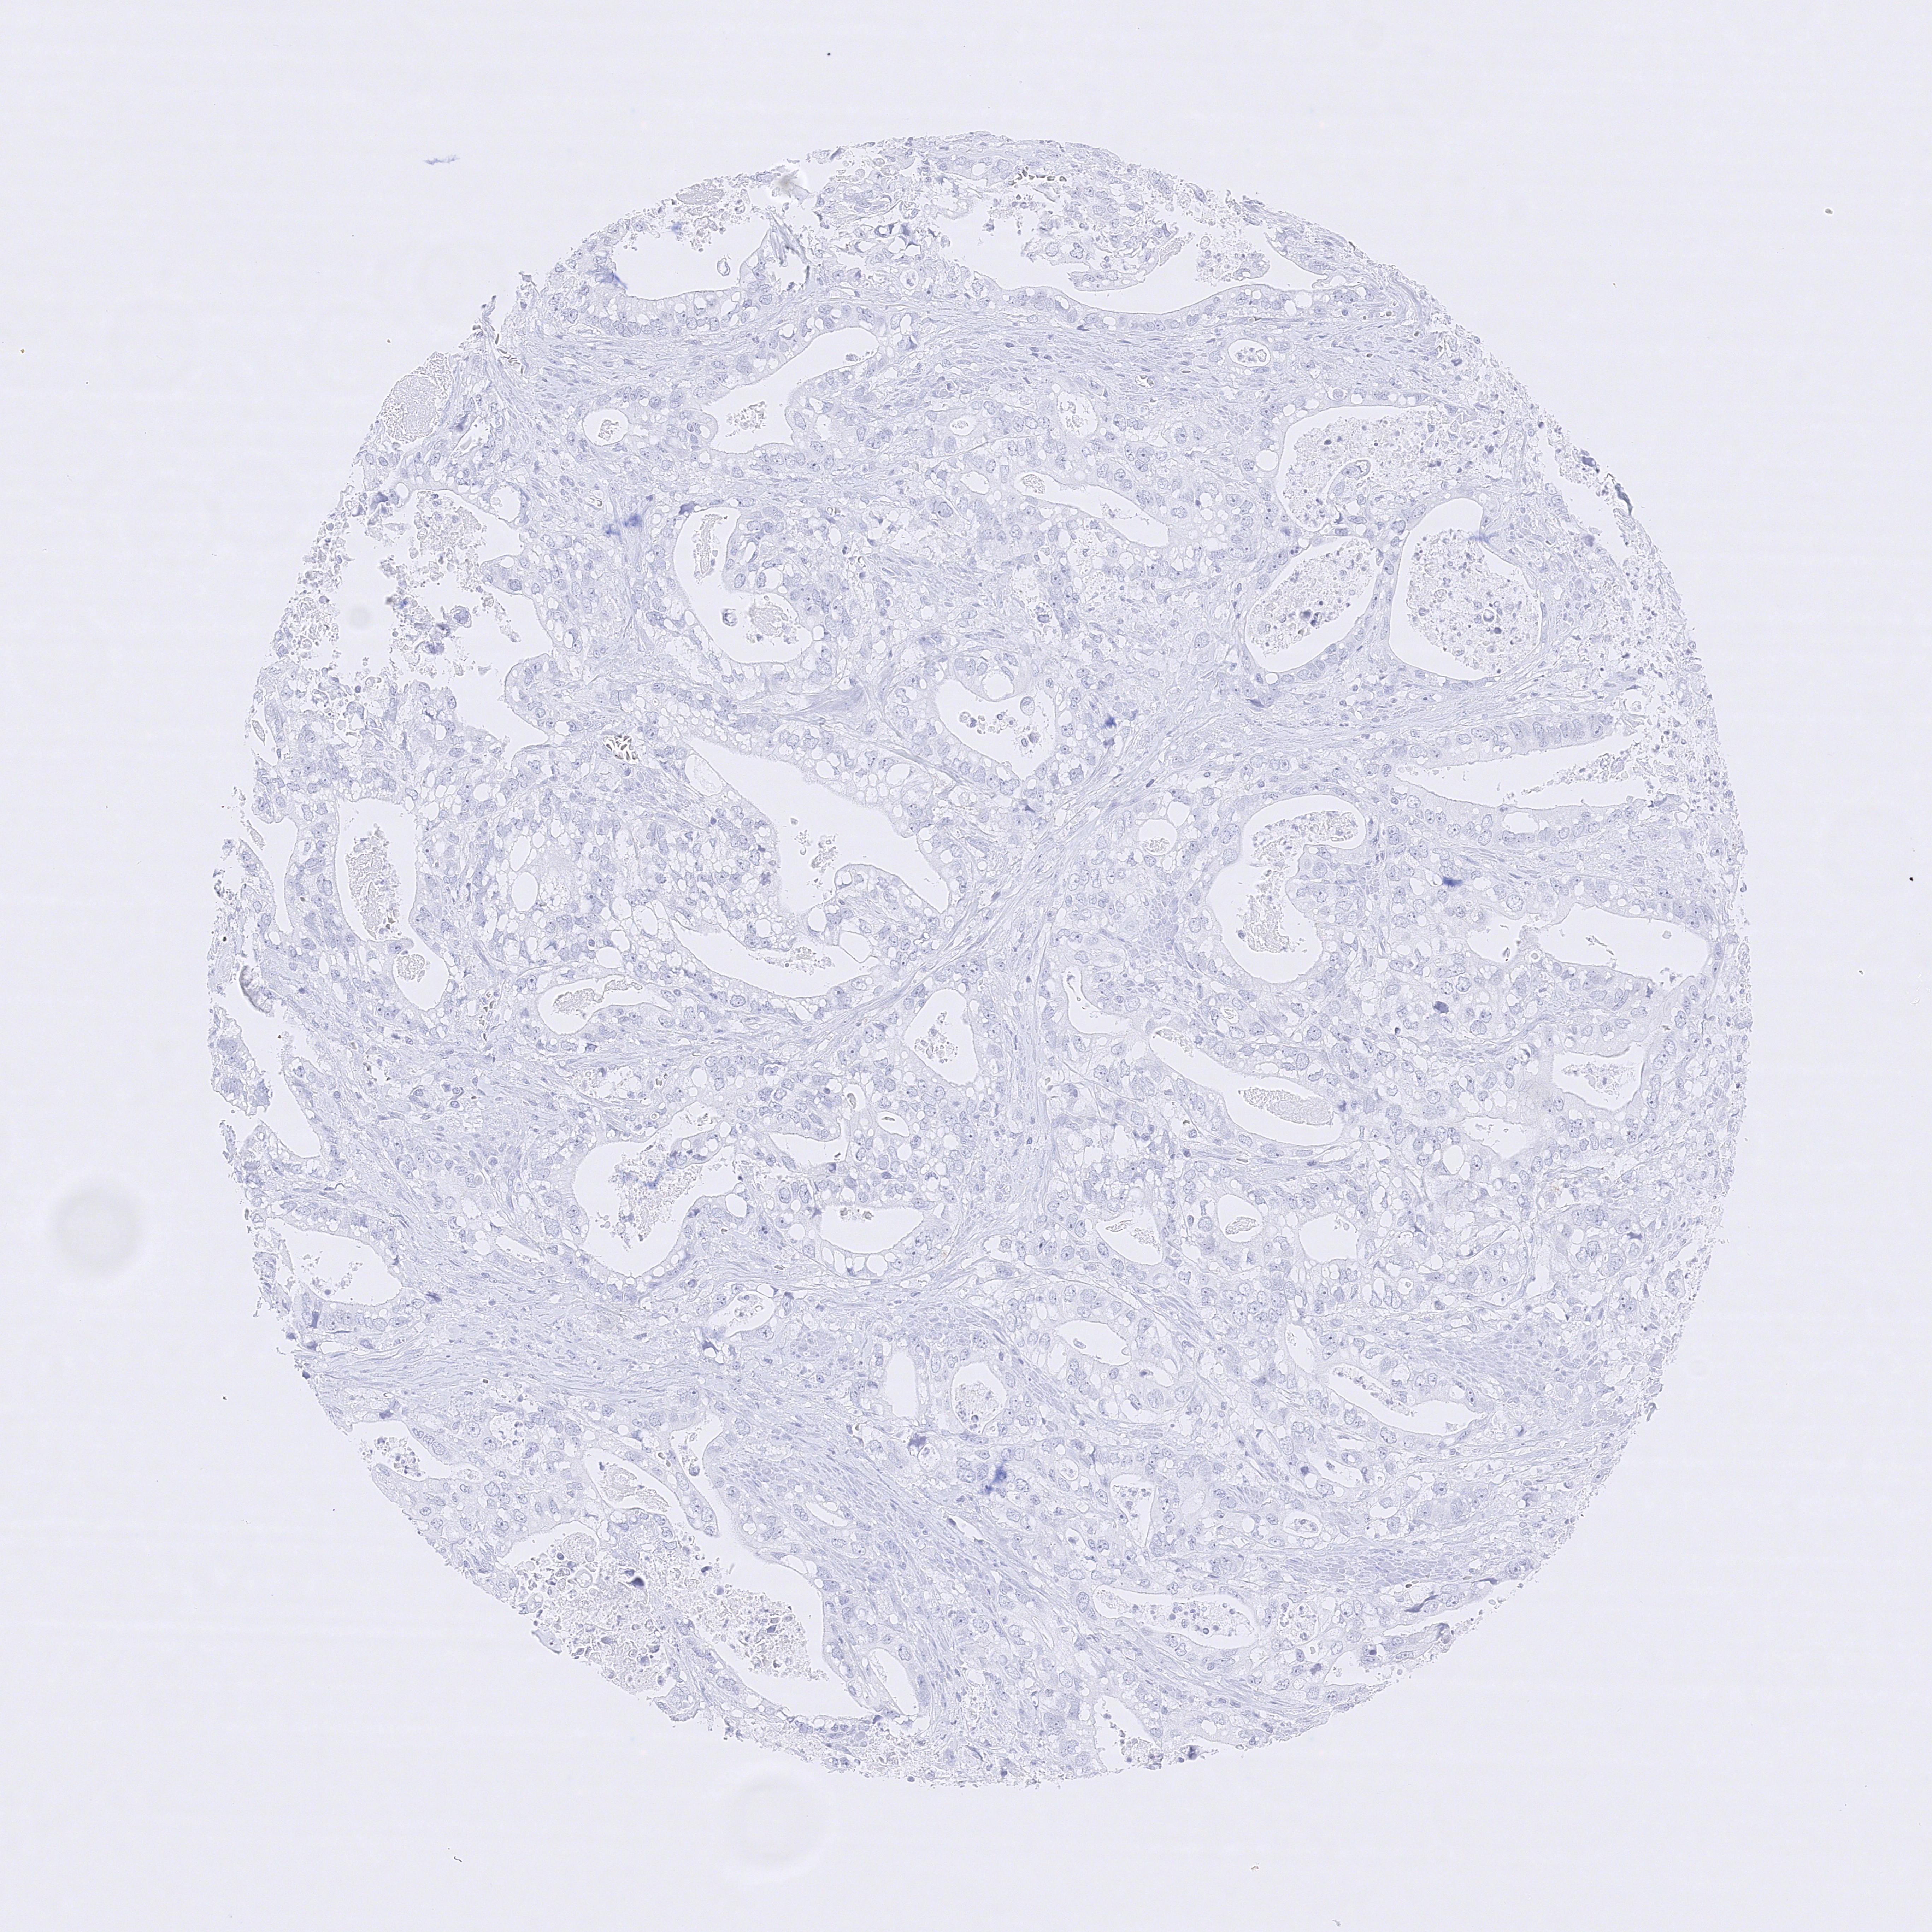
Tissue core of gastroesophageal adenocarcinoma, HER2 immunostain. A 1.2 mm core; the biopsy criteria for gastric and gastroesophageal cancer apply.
HER2 score: 0
Interpretation: negative